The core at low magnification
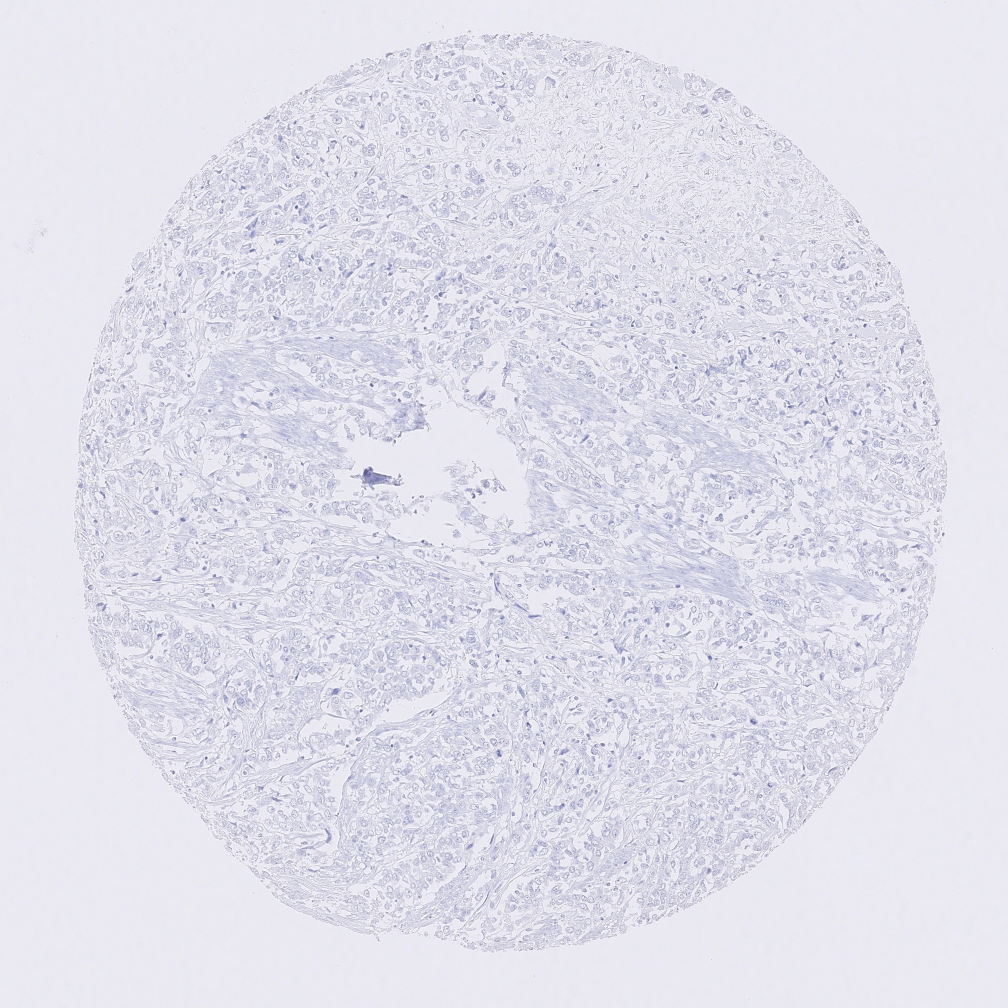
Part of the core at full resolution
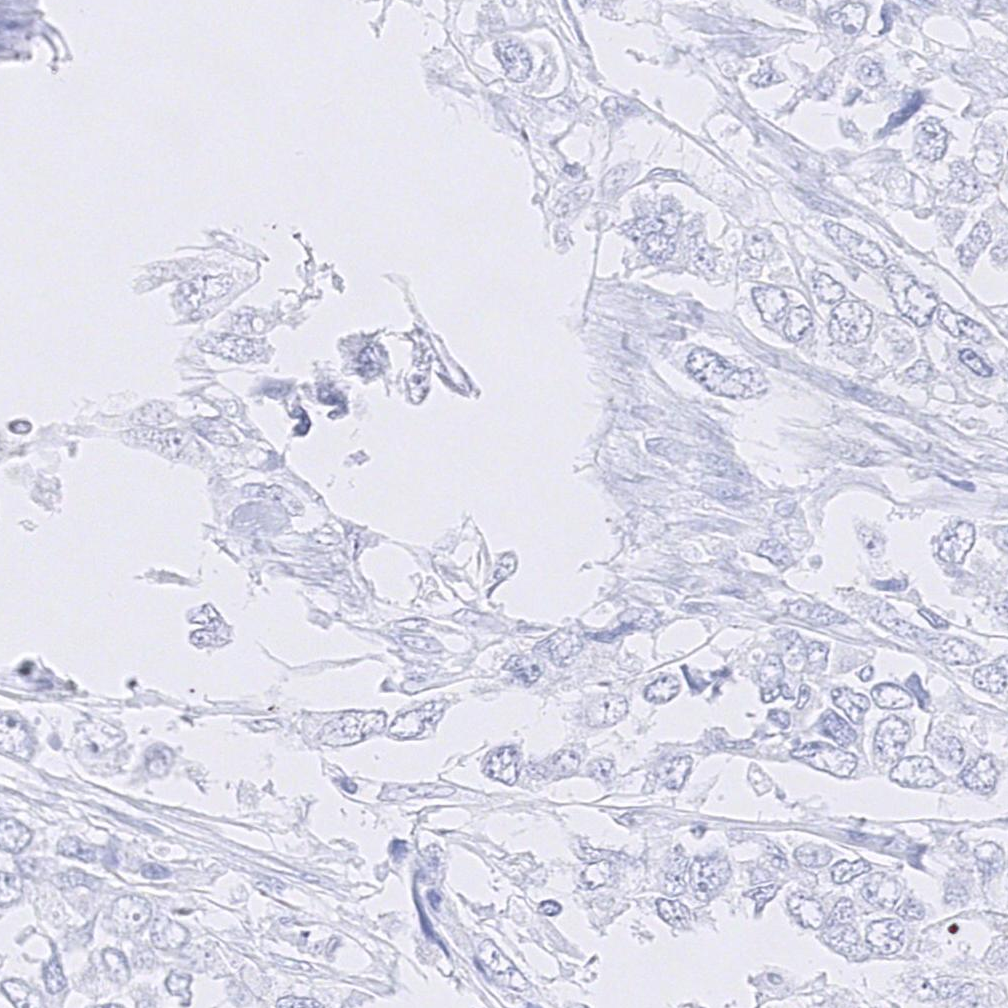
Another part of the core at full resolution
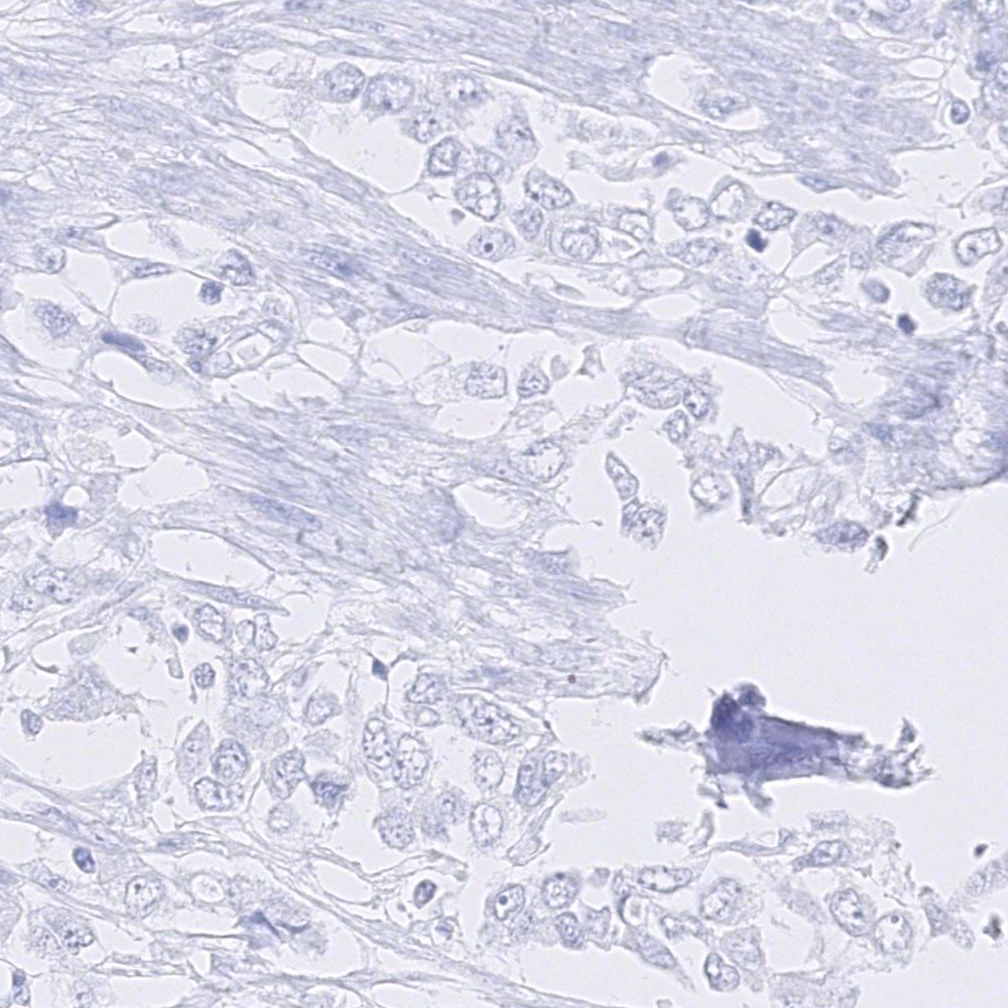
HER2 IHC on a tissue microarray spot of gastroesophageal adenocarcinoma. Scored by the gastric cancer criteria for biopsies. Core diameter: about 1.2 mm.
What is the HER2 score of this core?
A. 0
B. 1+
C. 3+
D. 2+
A. 0